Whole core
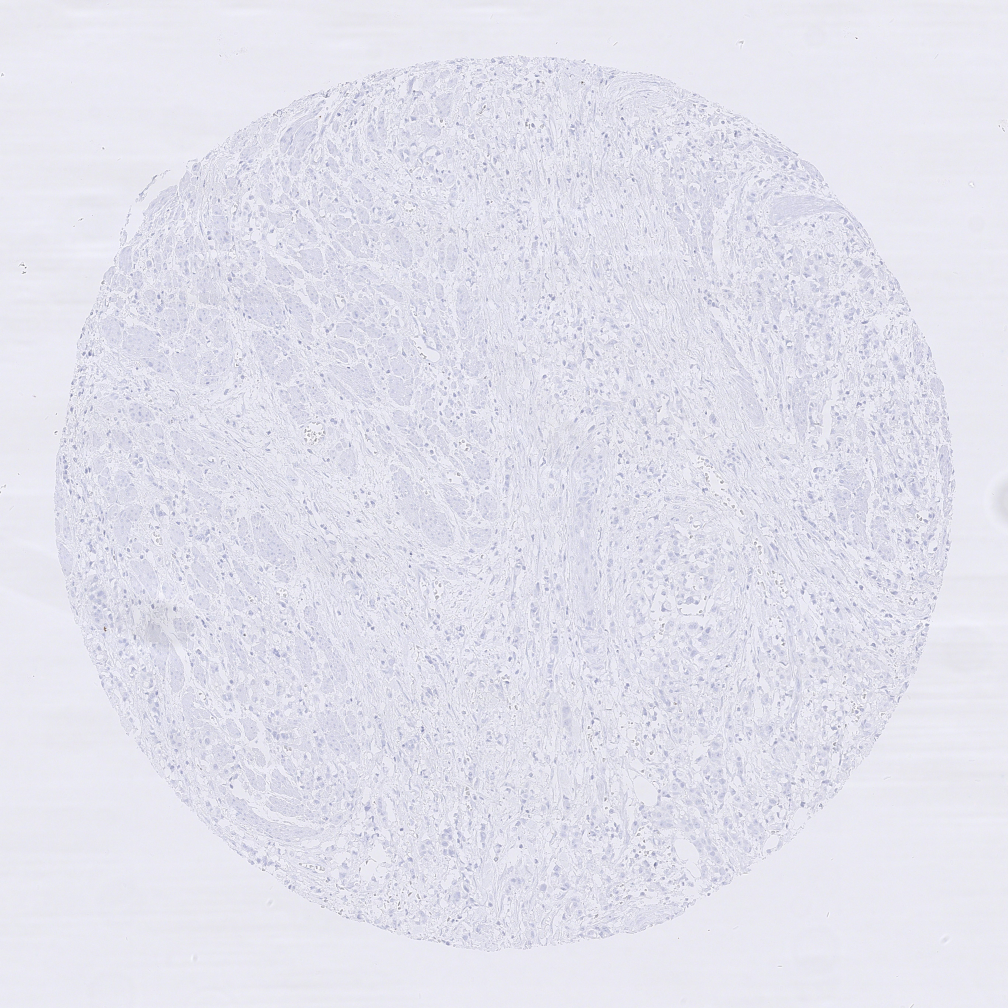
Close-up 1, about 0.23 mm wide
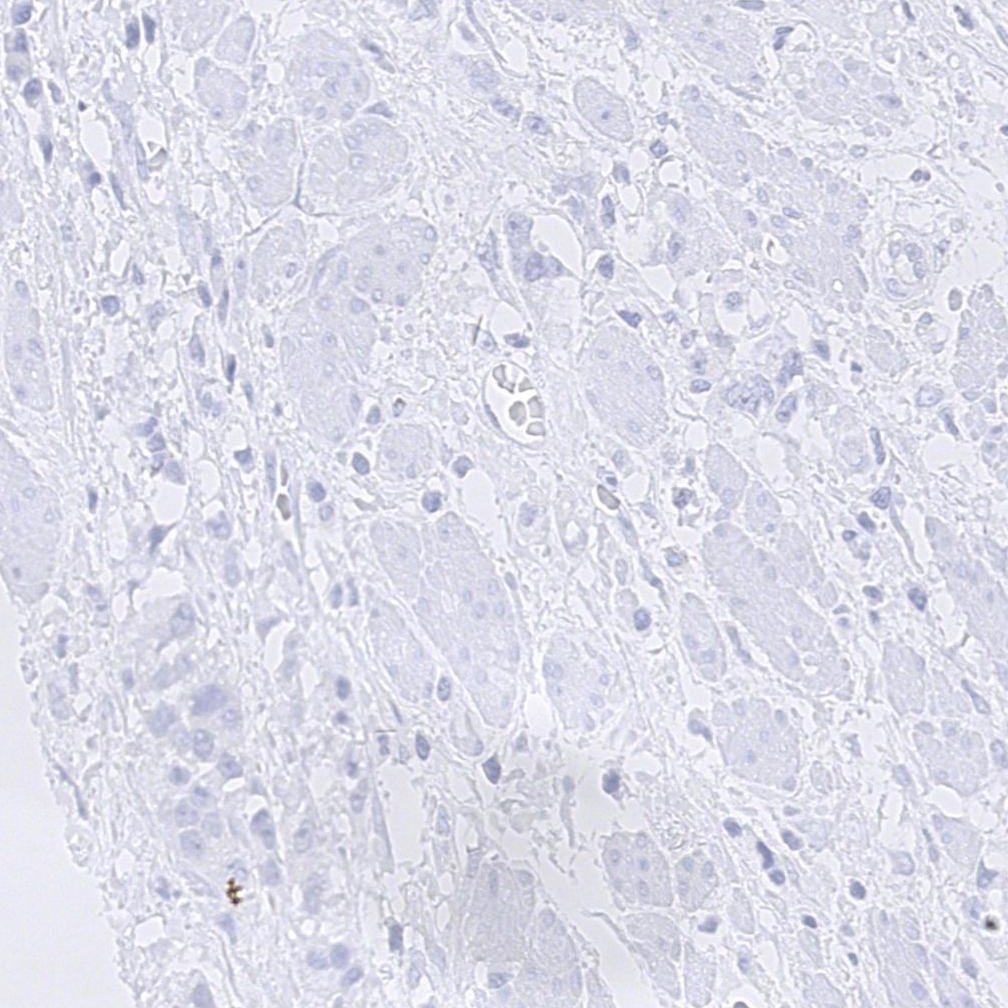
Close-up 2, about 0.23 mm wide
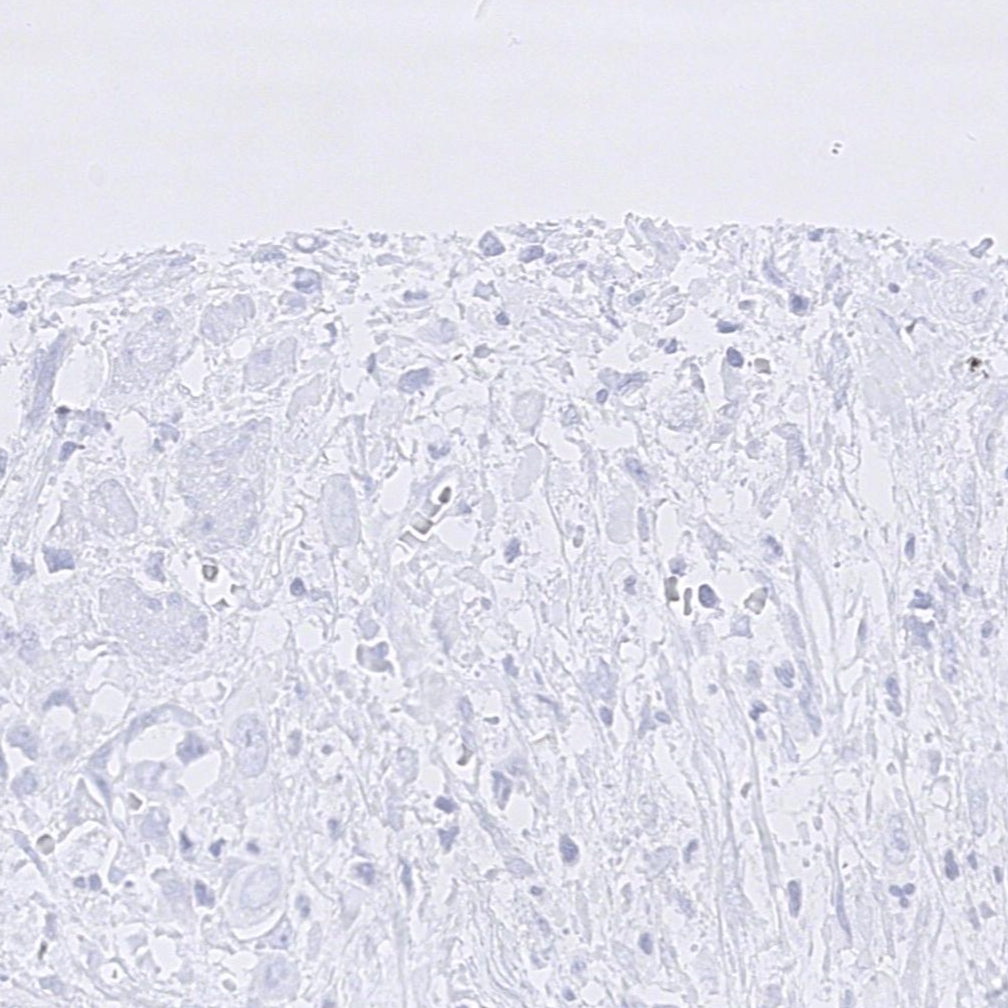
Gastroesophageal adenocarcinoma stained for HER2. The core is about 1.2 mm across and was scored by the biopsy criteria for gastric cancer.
Score 0, which is negative.